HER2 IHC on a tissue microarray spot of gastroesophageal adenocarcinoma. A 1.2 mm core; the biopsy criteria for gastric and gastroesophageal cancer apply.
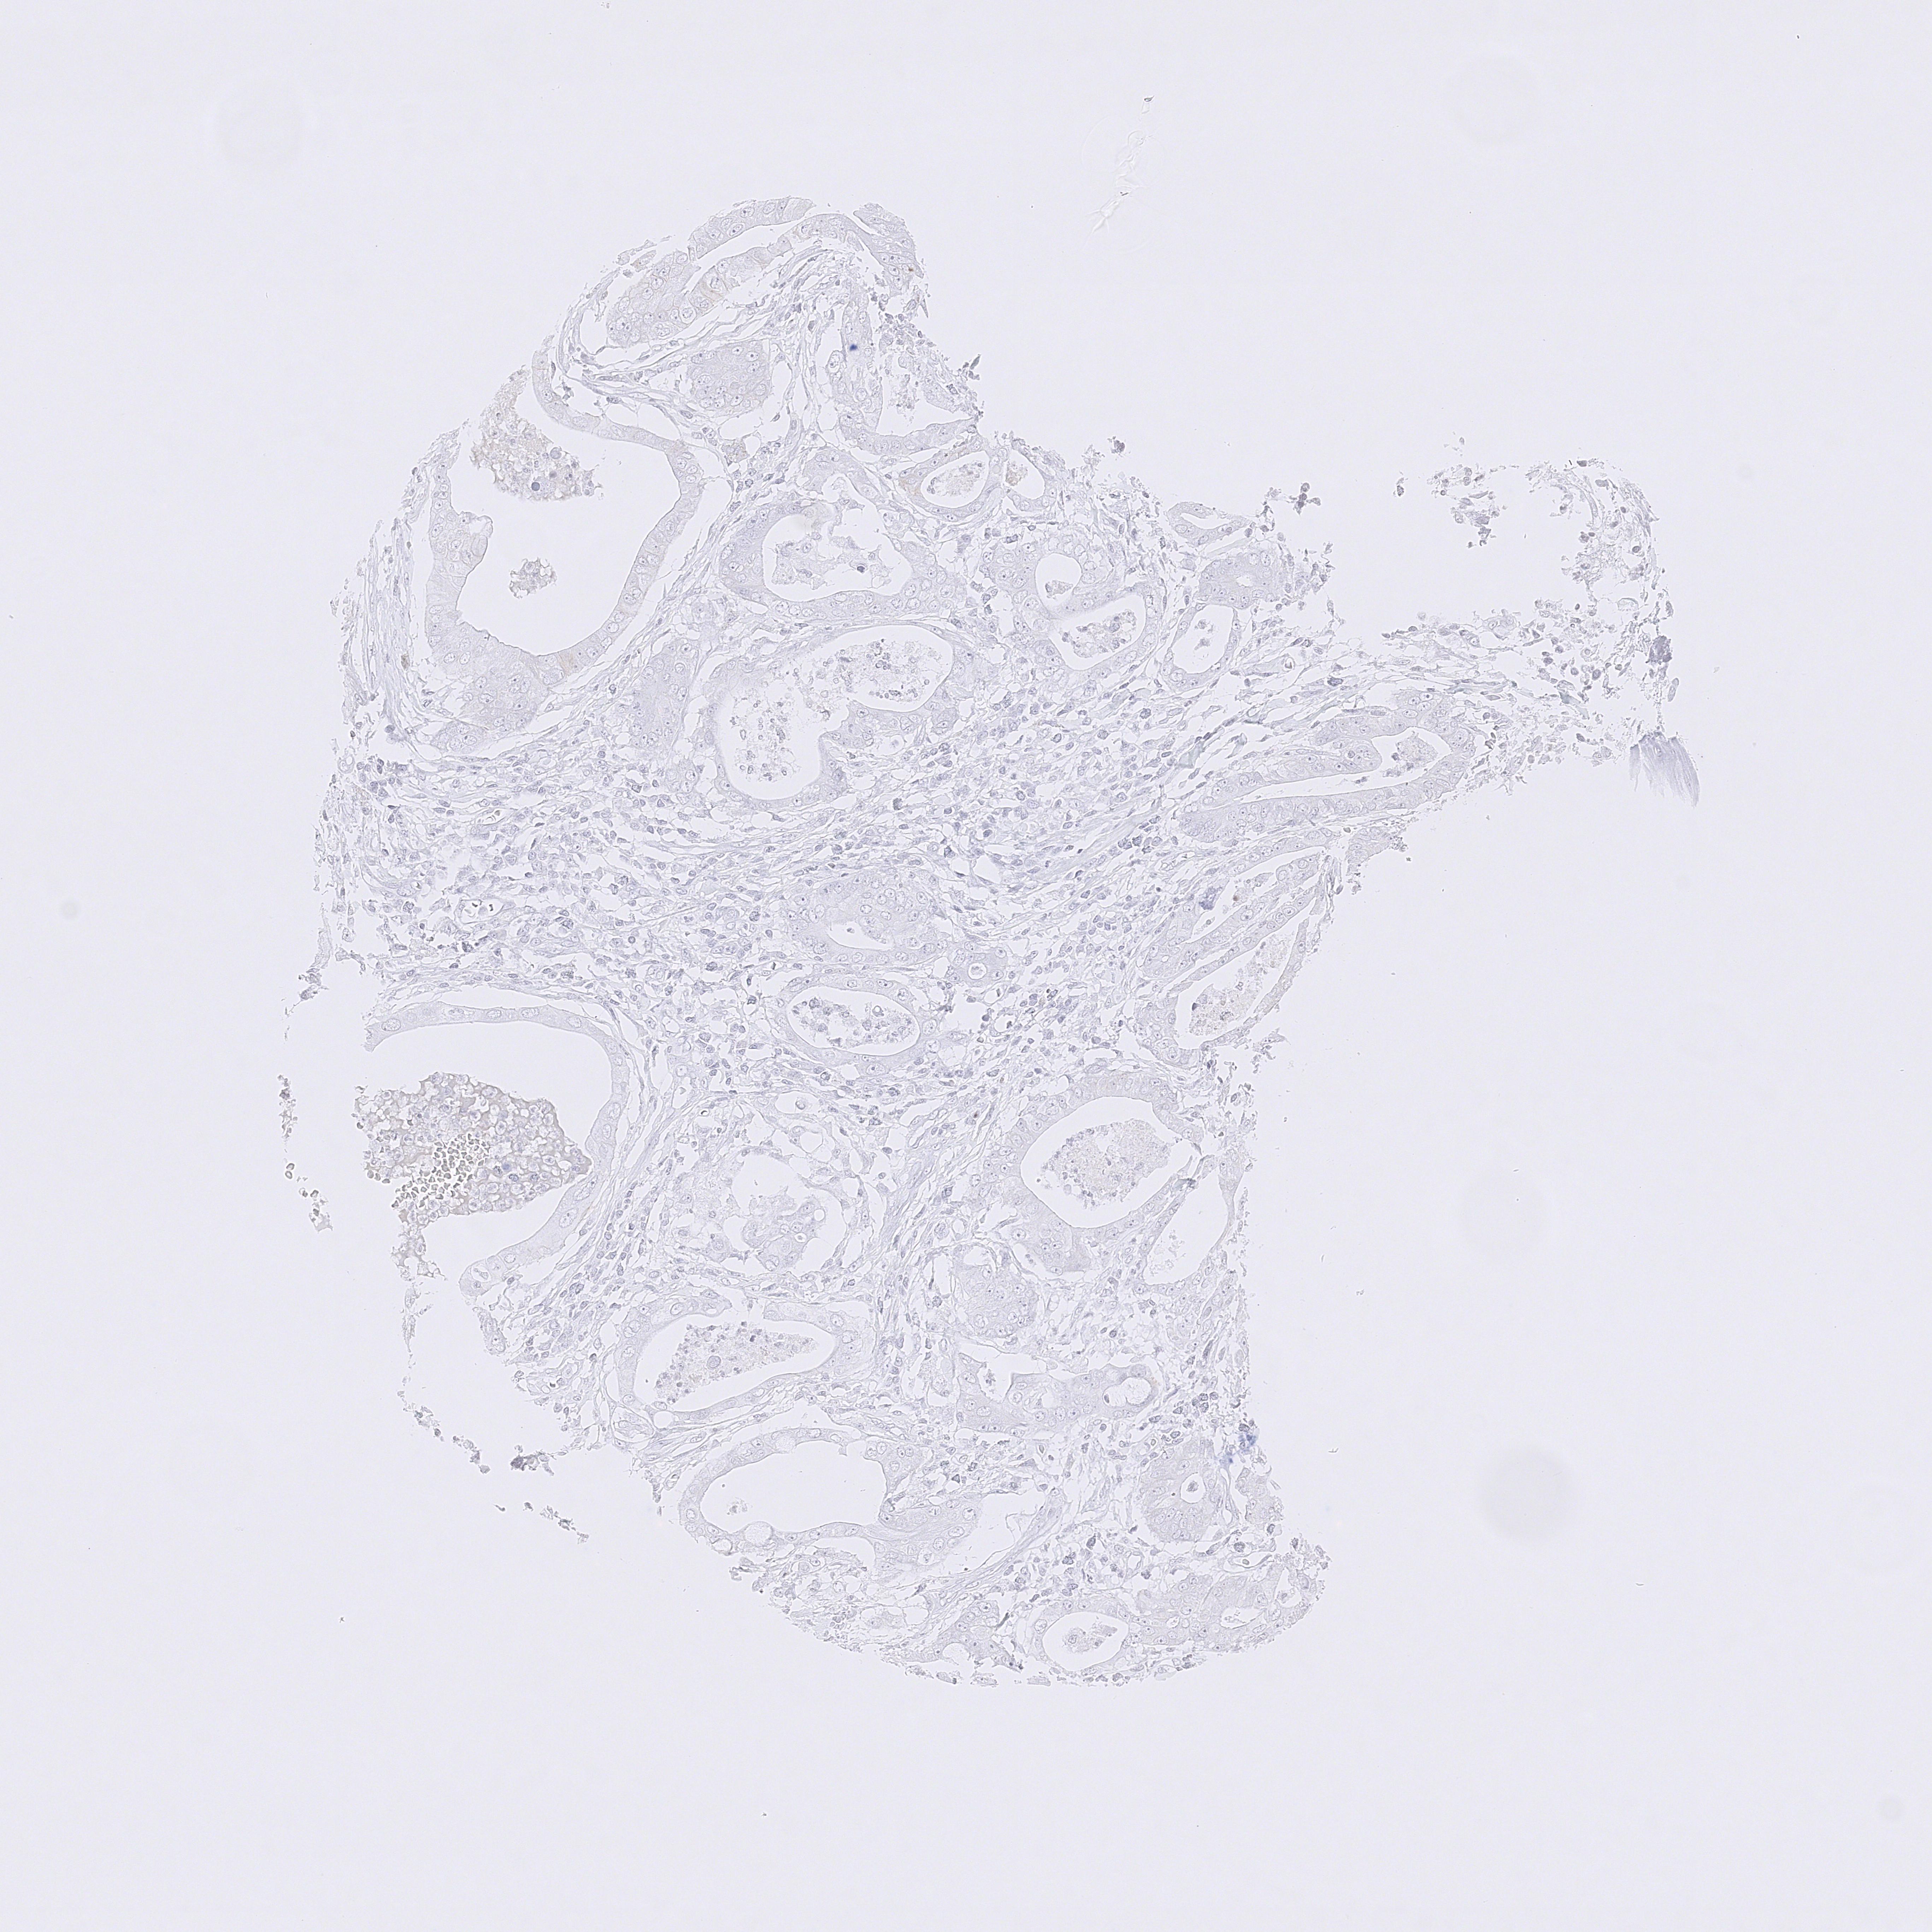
HER2 score: 0
Interpretation: negative